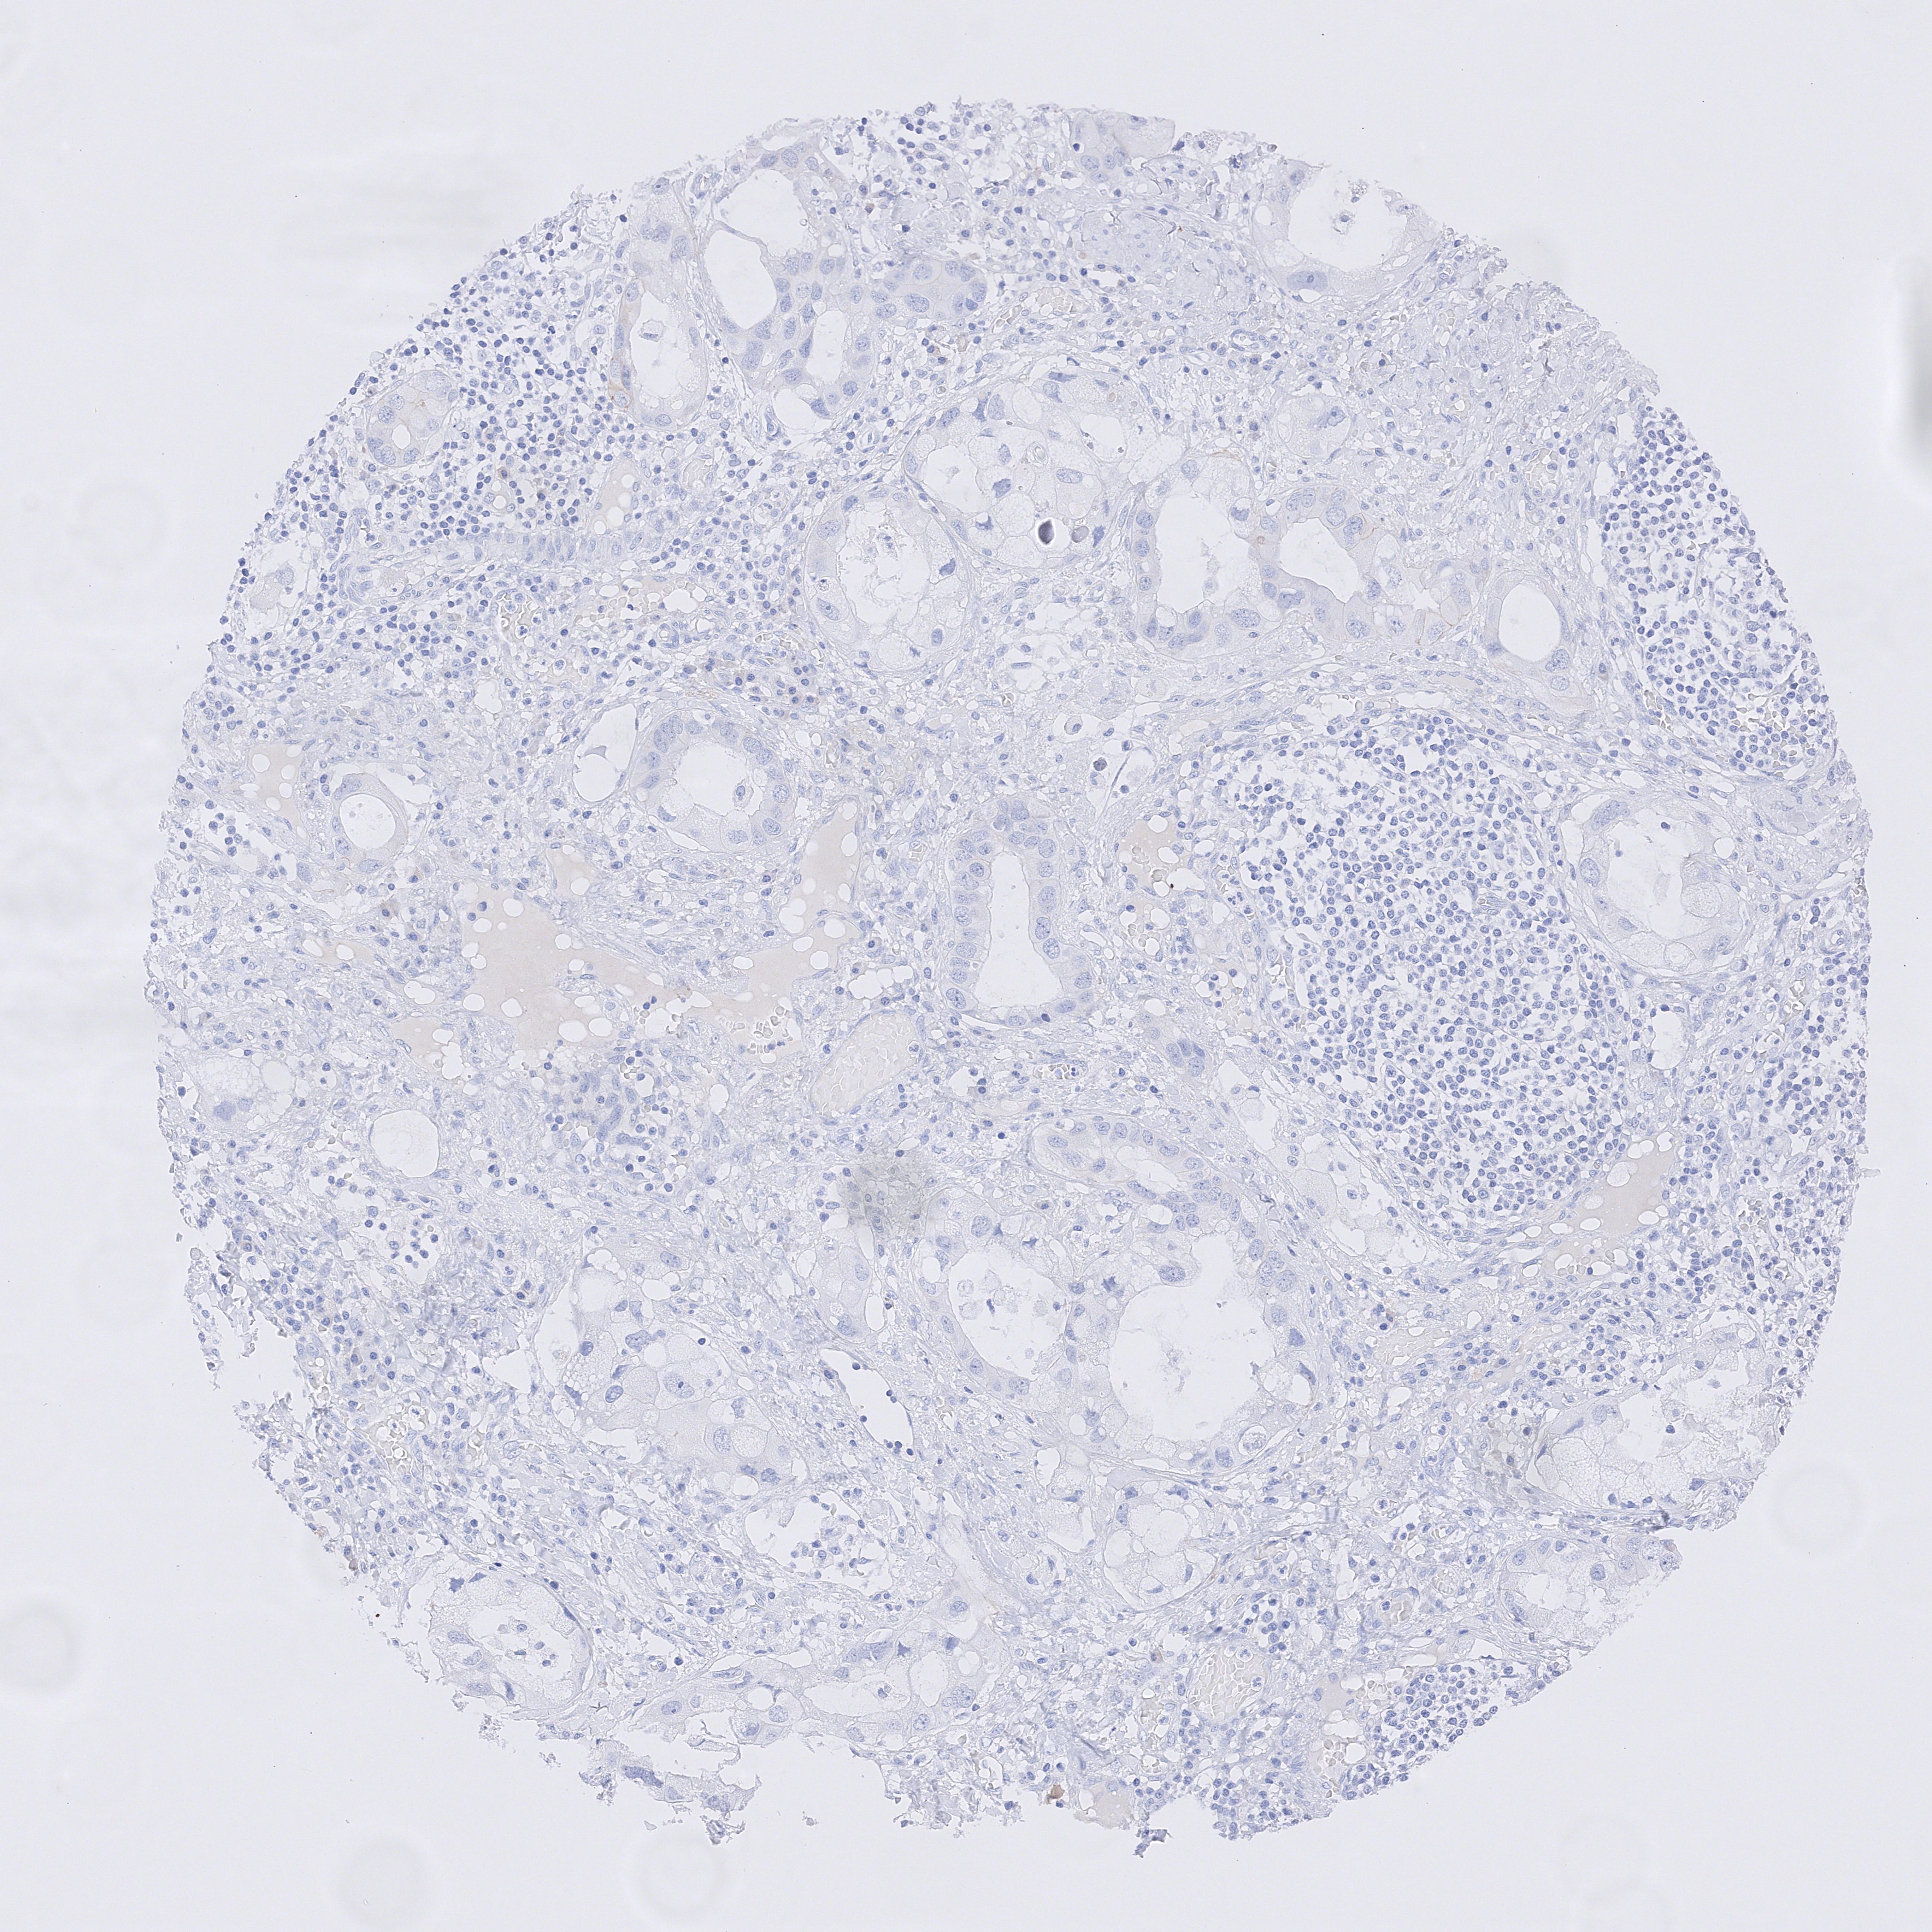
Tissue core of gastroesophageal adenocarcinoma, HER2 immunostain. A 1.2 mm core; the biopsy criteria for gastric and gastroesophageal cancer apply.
This core's HER2 status is negative.